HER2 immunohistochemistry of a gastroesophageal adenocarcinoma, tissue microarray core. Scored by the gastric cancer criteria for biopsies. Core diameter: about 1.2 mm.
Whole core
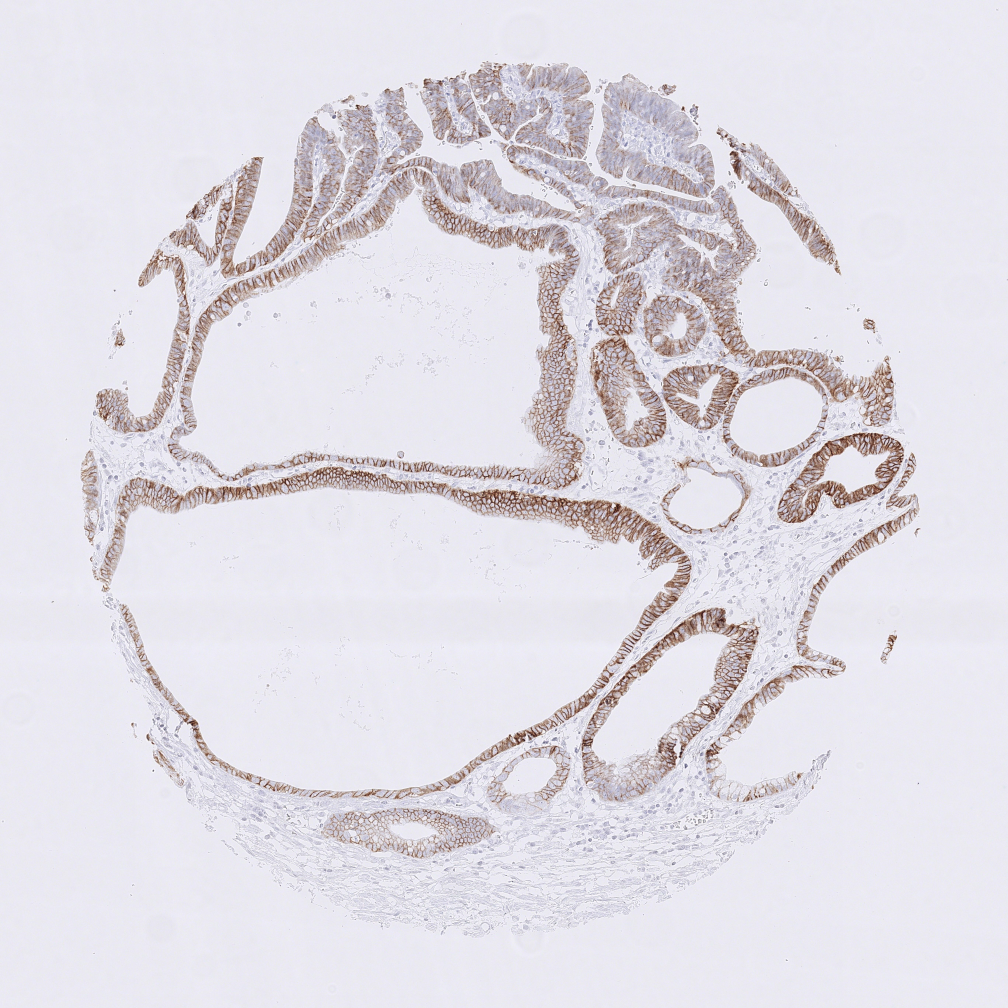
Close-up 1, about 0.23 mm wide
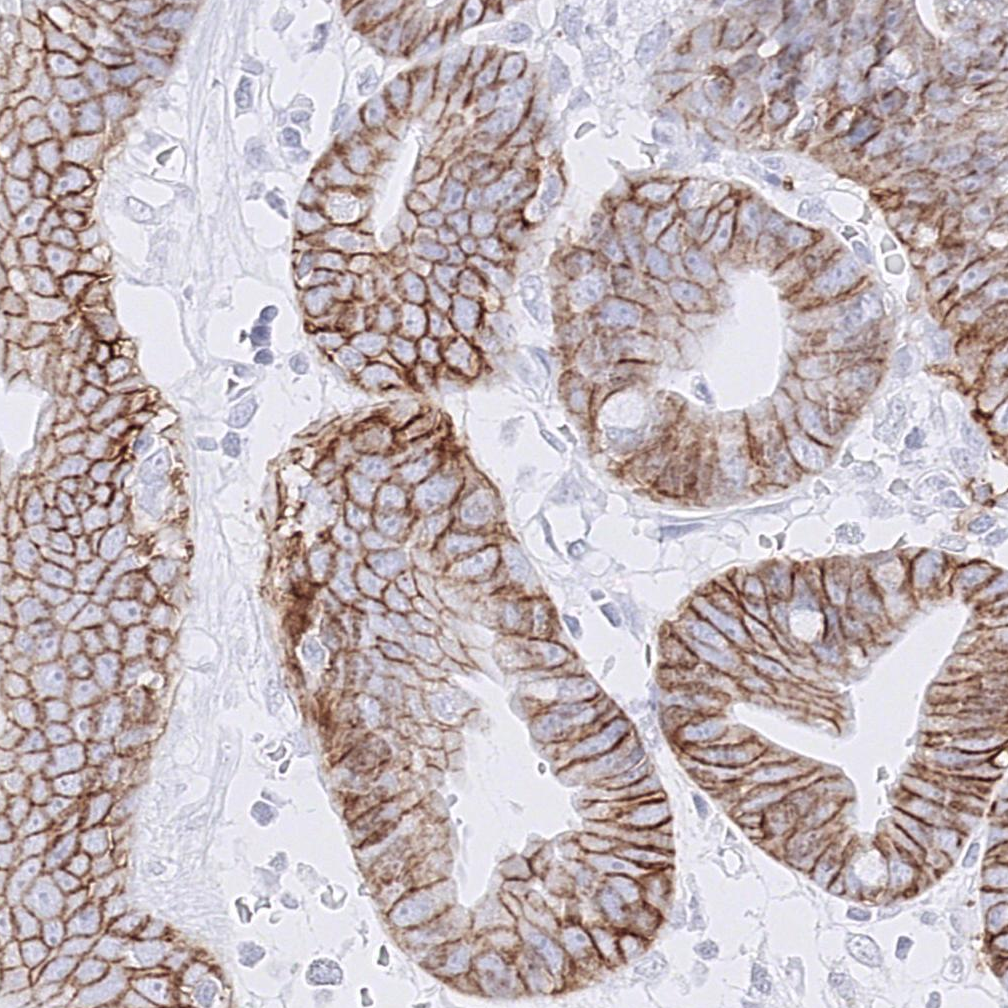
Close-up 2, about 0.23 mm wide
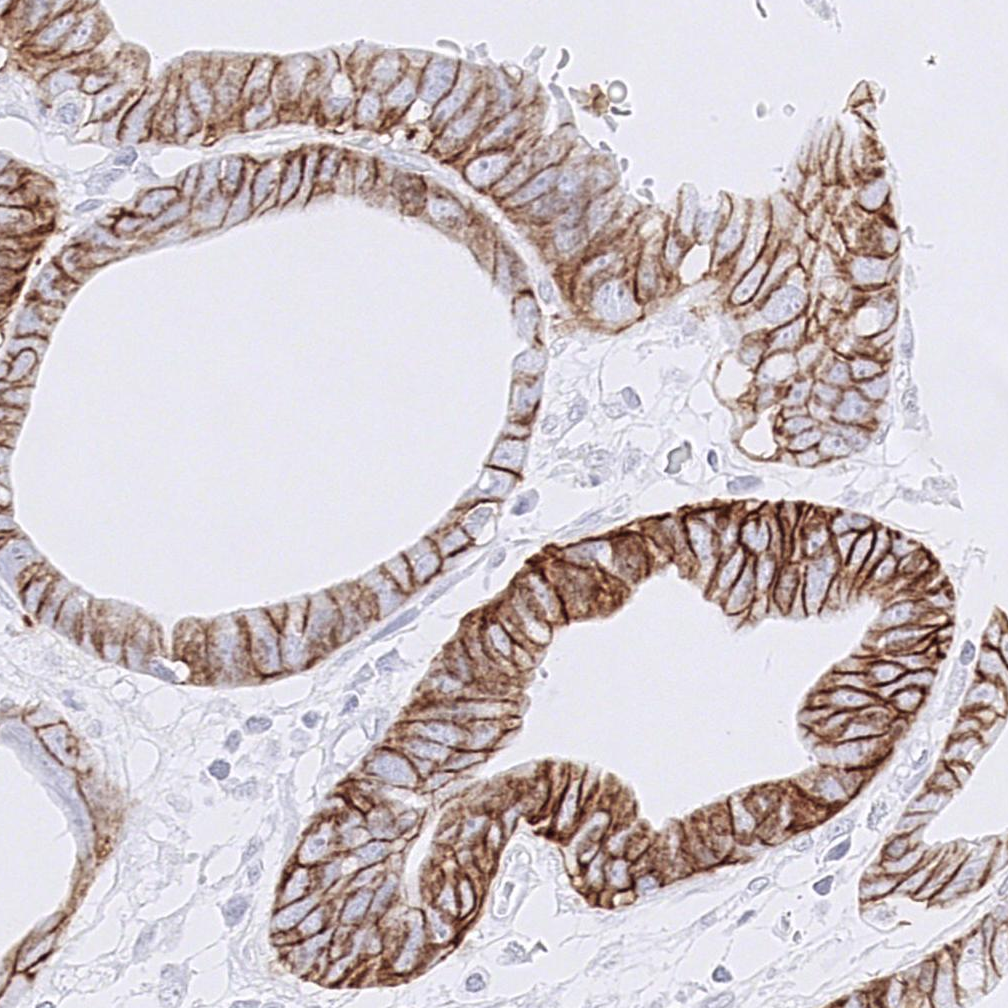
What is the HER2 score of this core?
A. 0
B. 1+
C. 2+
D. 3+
D. 3+